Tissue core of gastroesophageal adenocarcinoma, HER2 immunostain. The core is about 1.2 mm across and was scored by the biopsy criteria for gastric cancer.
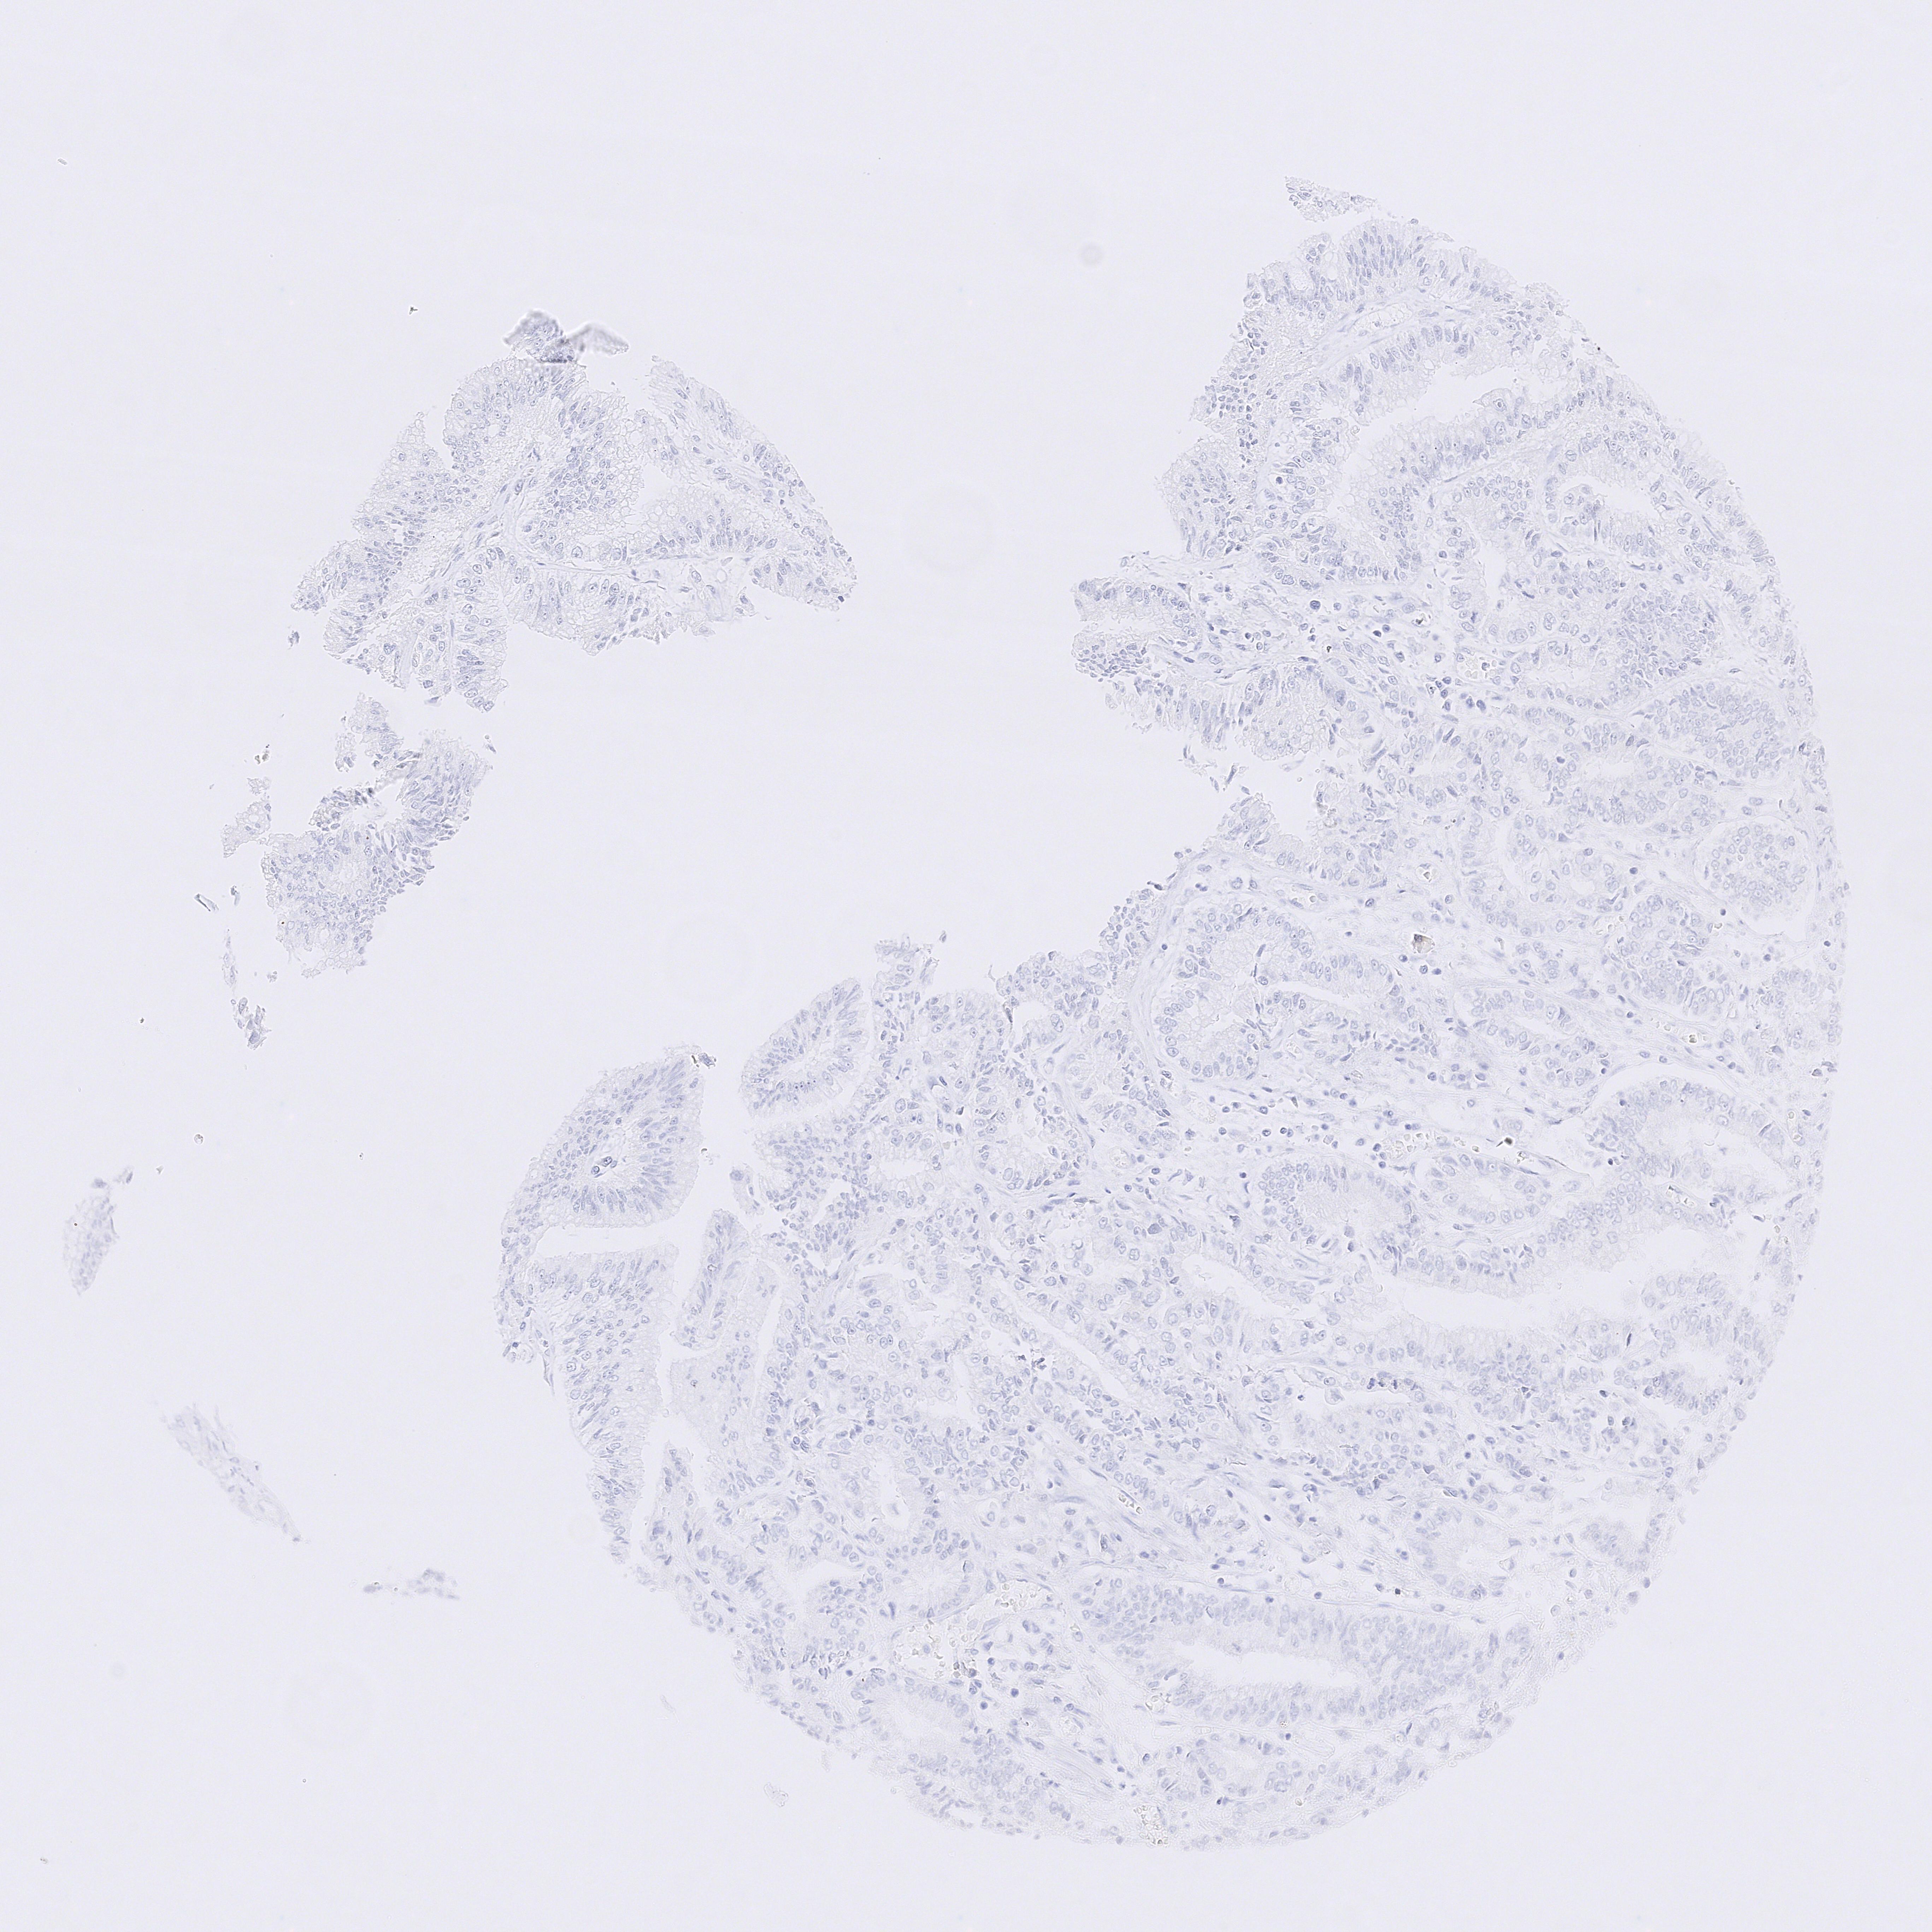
{"her2_ihc_score": "0", "interpretation": "negative"}